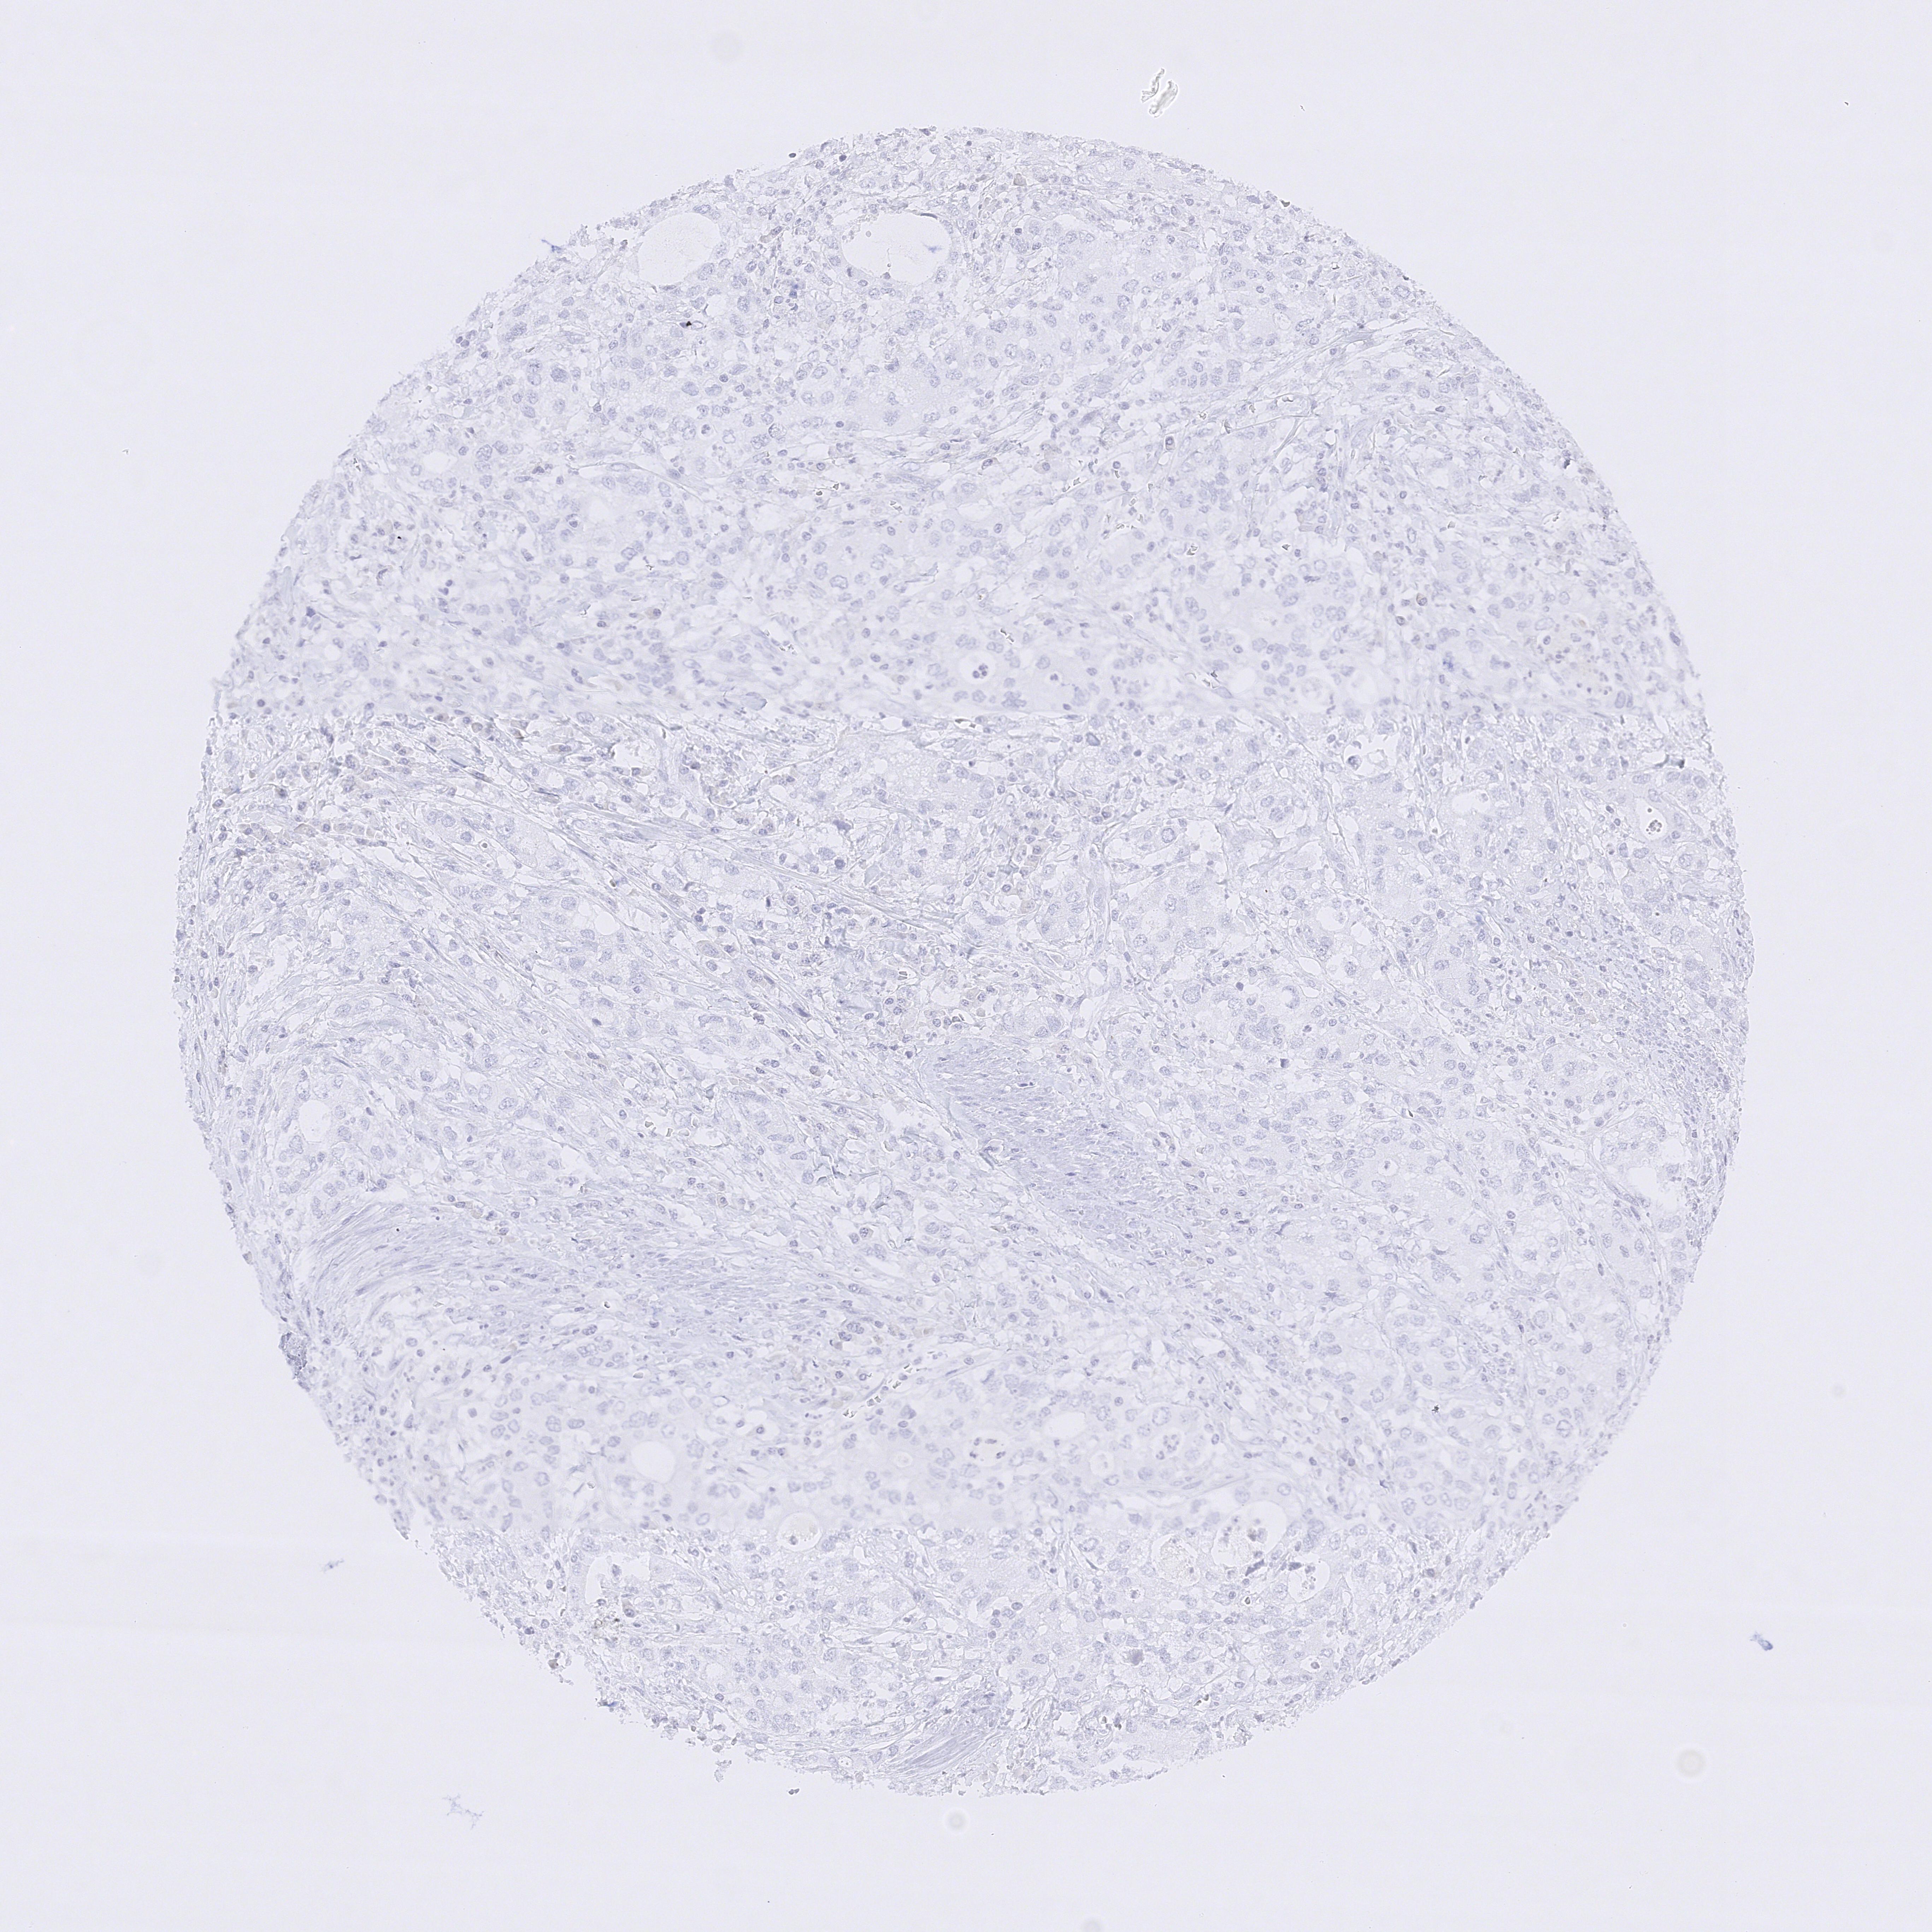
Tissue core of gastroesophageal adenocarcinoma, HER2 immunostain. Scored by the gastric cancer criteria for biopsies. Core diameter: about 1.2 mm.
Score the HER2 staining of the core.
Score 0, which is negative.